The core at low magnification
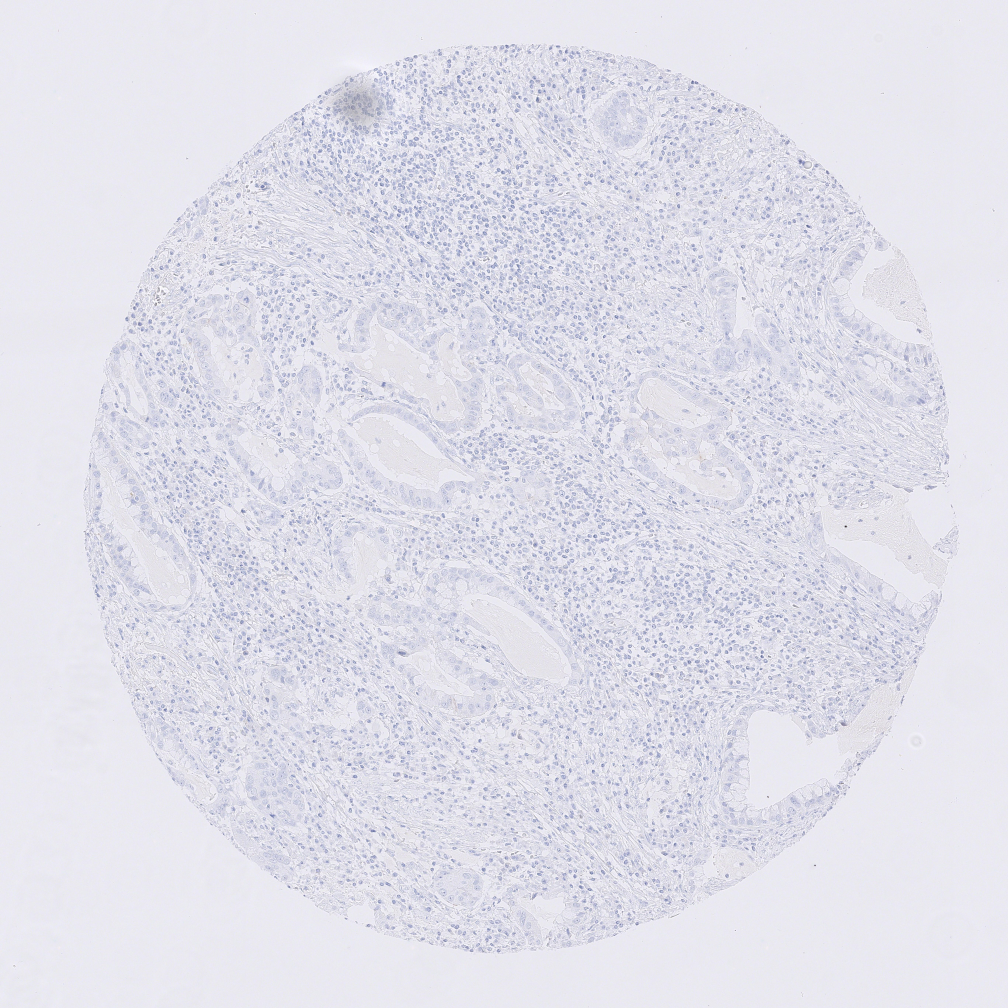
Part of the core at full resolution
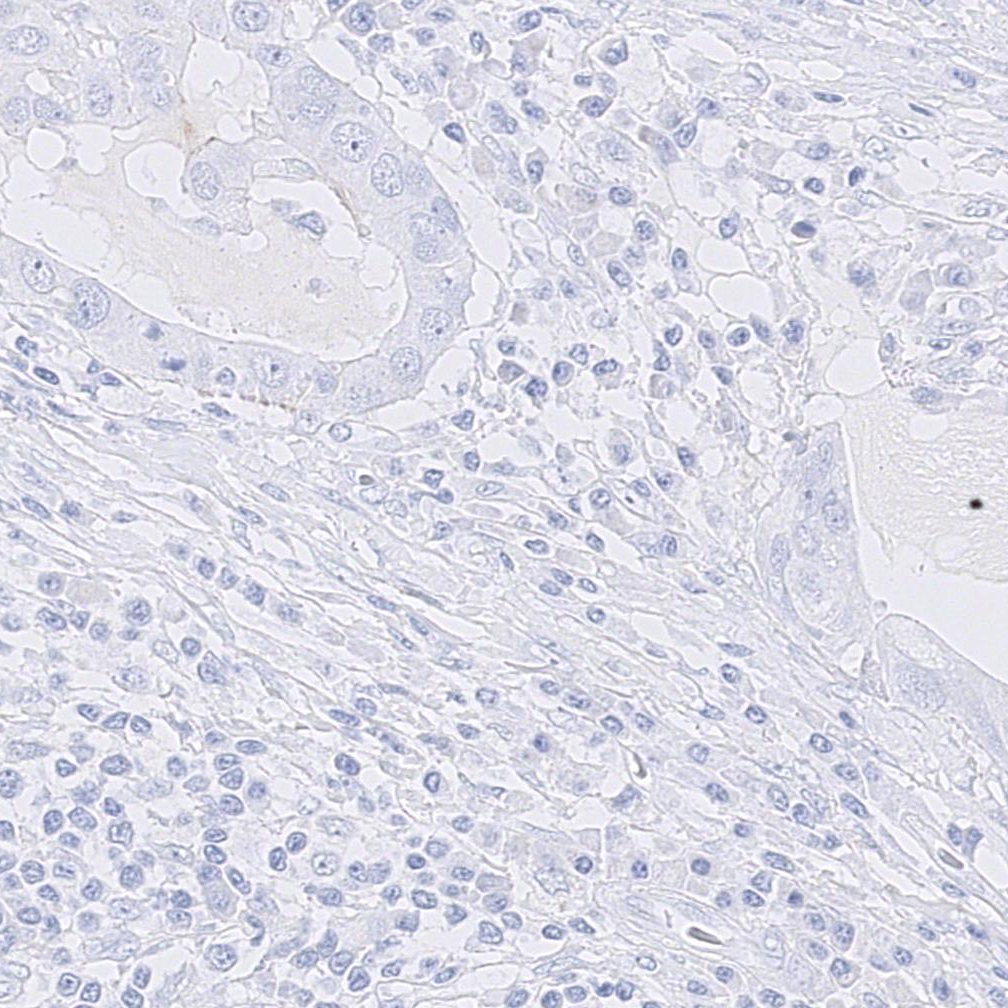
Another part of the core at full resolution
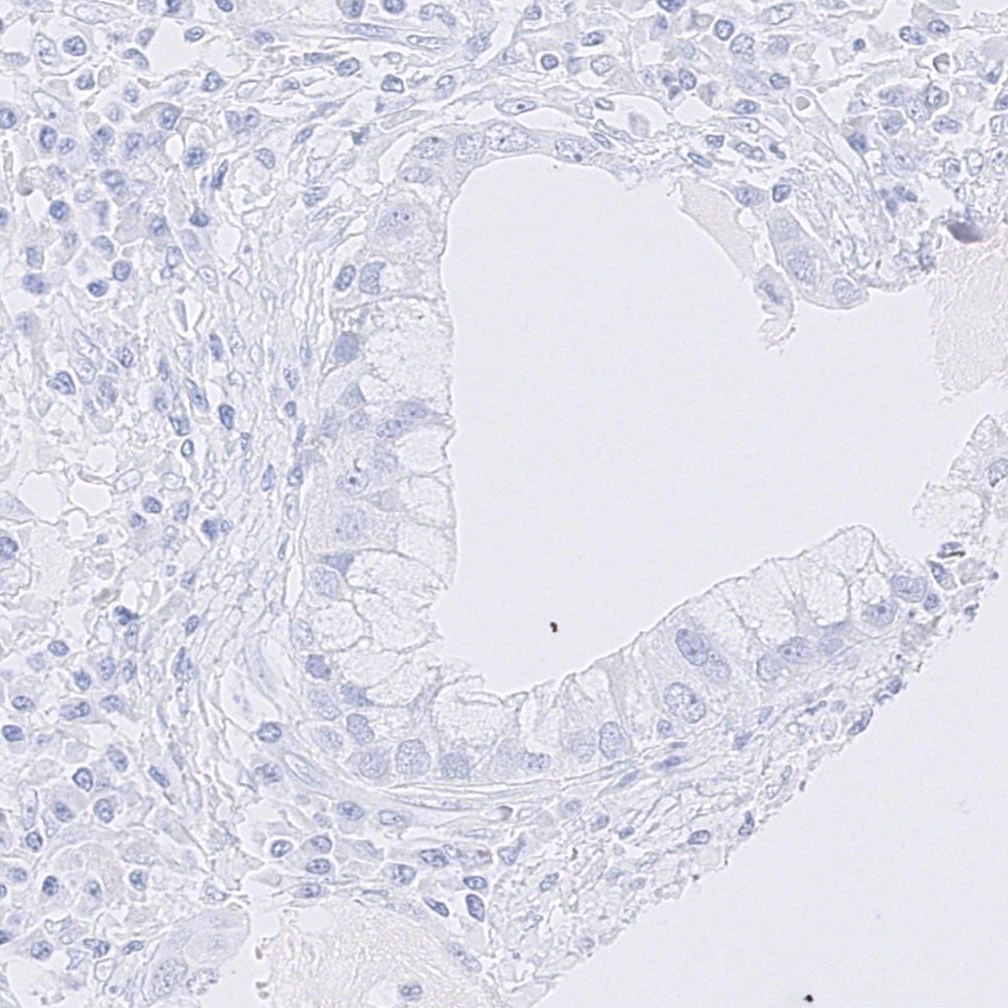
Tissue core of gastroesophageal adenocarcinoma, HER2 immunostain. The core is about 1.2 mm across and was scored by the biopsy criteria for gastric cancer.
HER2 score: 0
Interpretation: negative